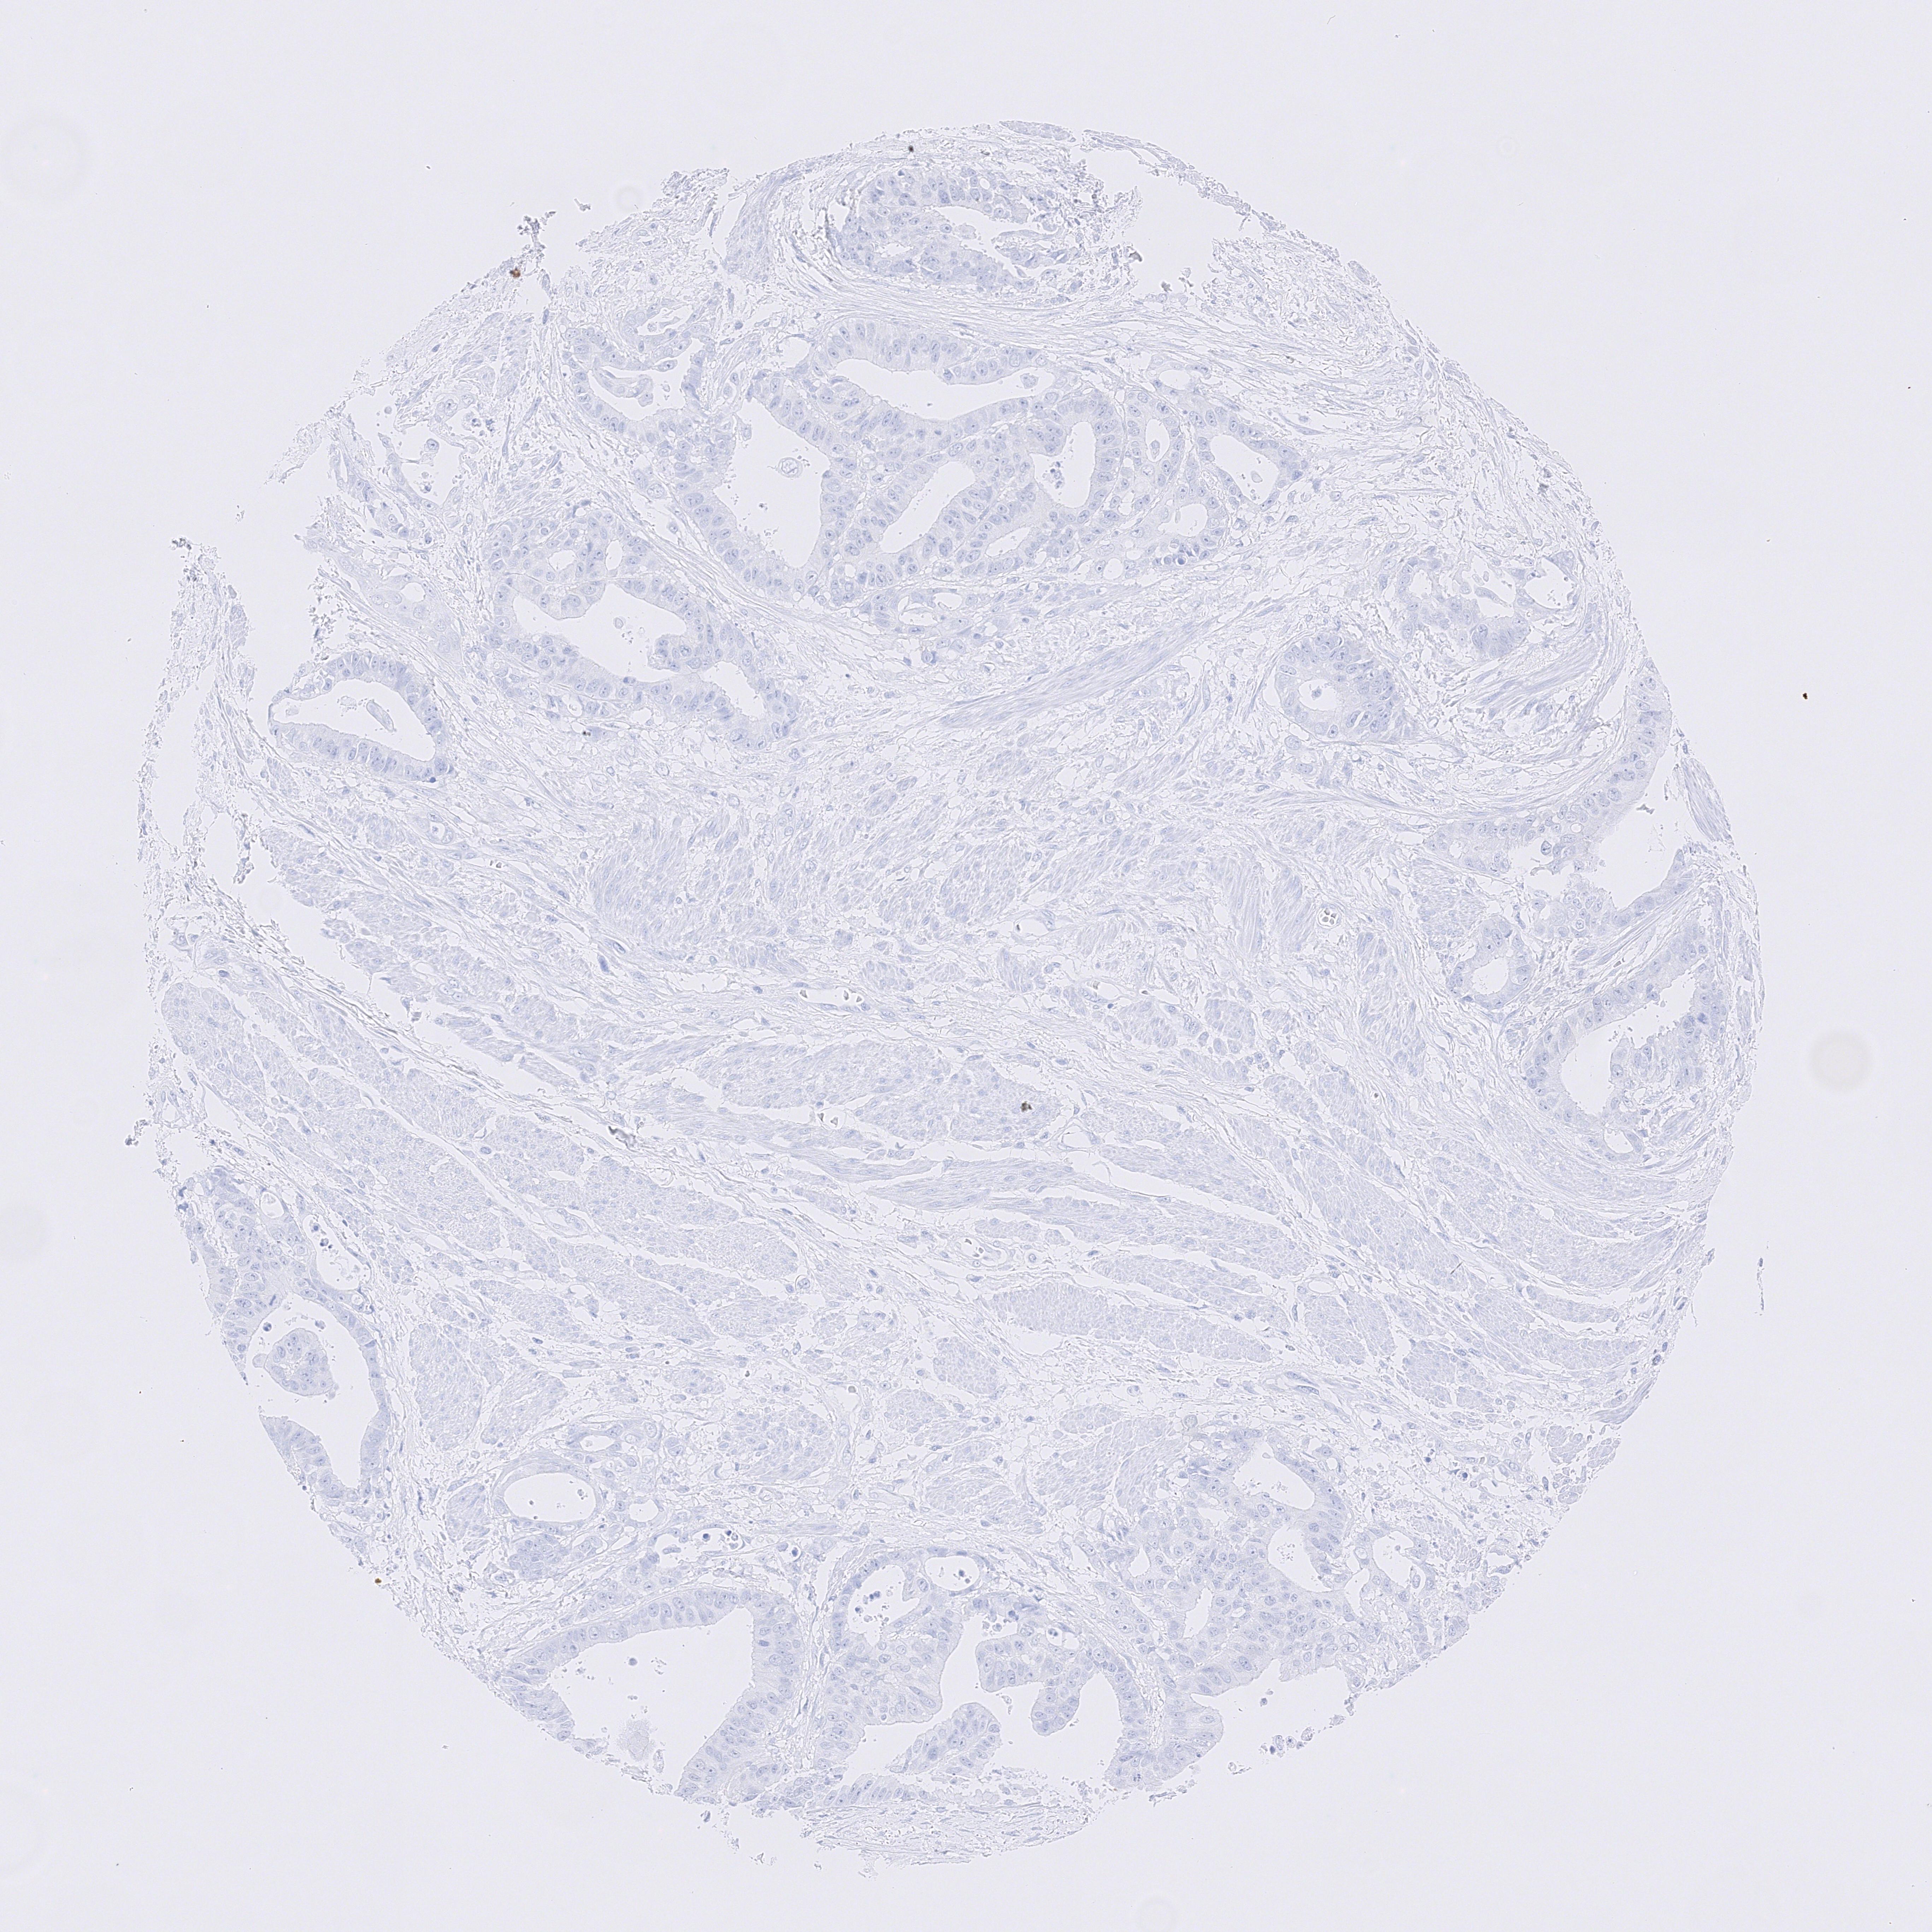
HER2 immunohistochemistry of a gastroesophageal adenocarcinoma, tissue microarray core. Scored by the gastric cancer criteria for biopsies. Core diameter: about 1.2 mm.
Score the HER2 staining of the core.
IHC score 0, negative.